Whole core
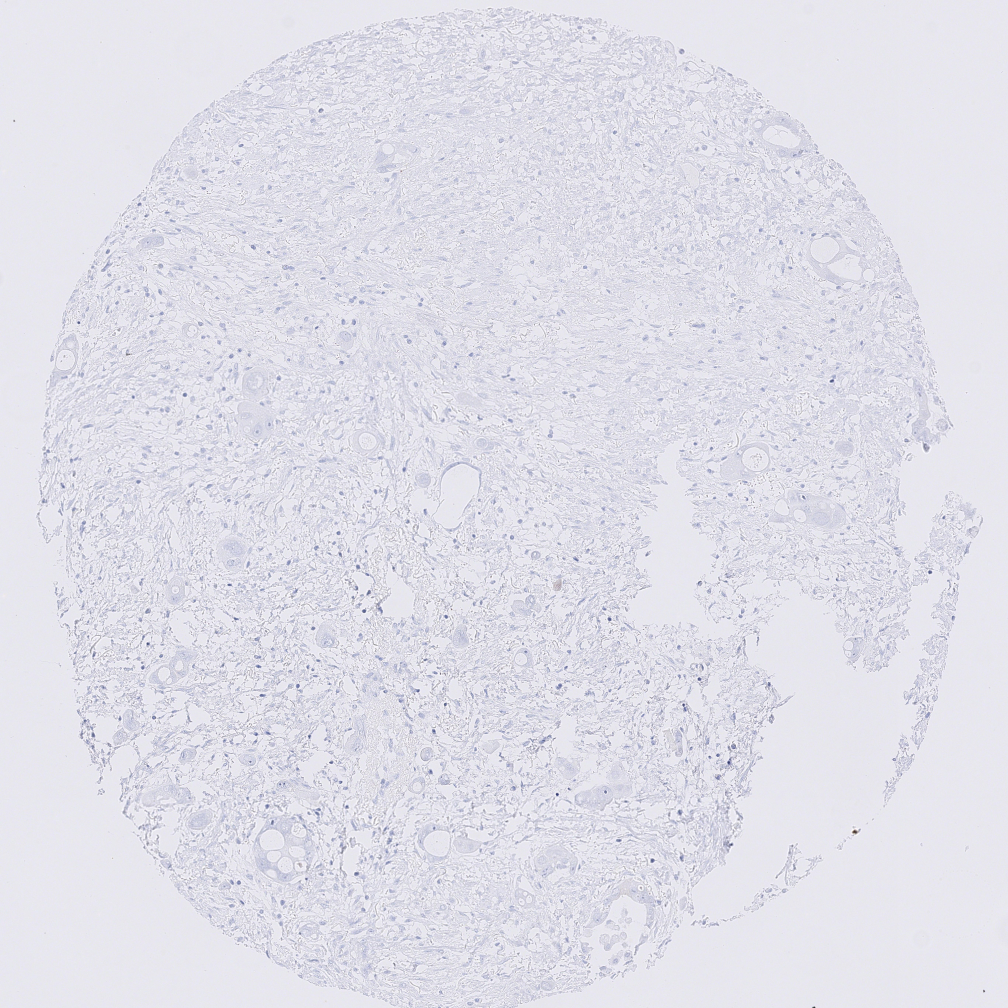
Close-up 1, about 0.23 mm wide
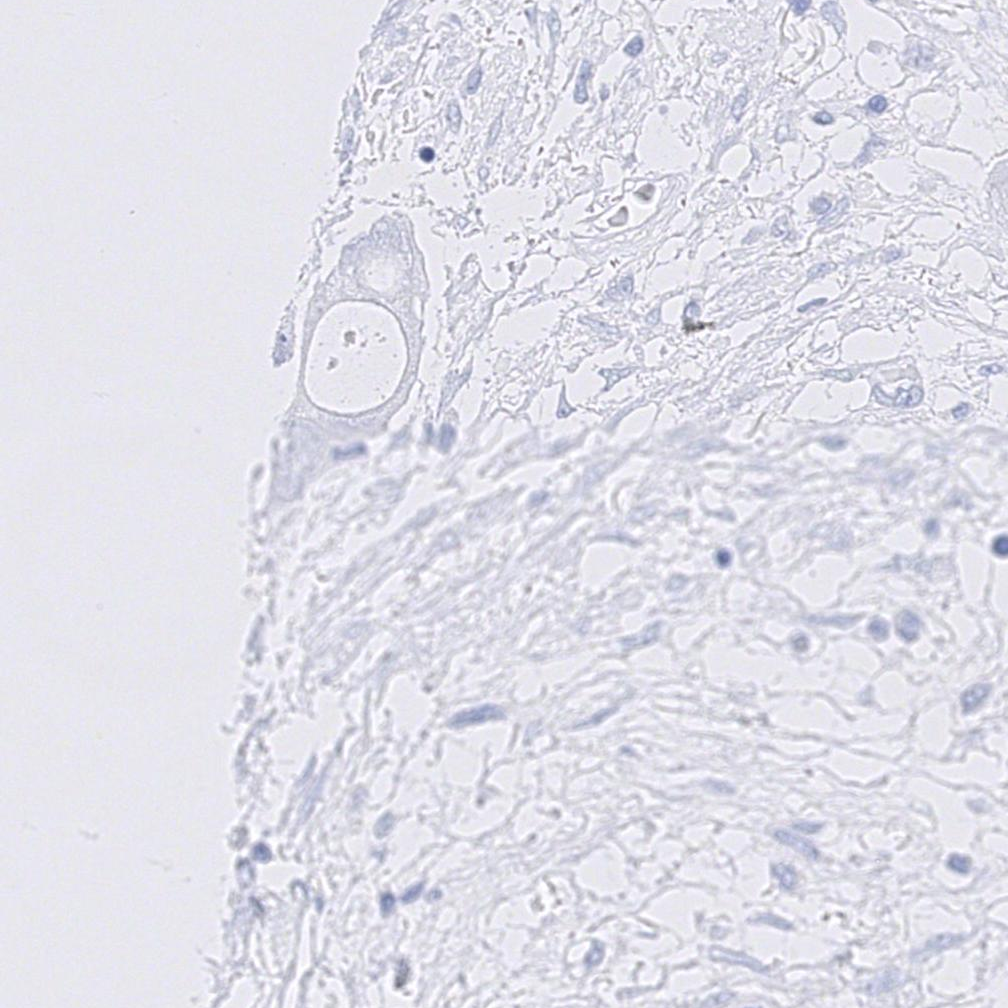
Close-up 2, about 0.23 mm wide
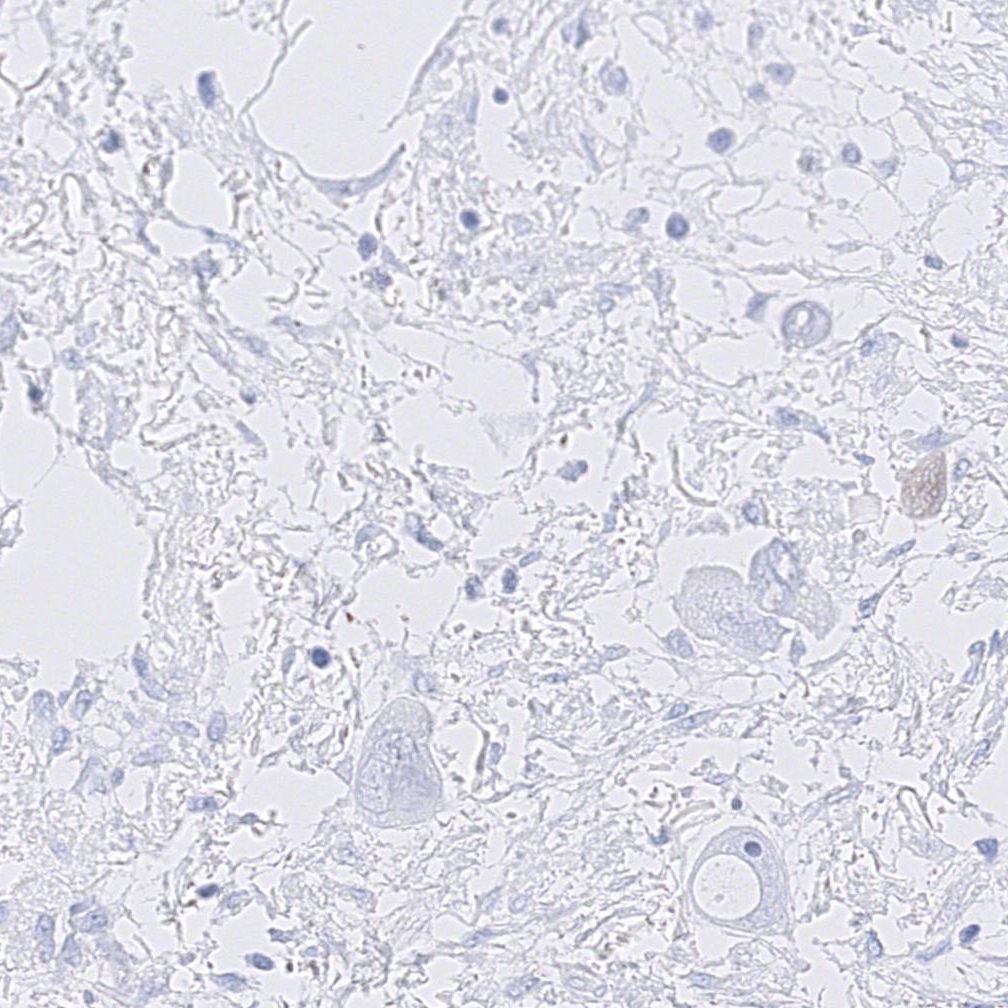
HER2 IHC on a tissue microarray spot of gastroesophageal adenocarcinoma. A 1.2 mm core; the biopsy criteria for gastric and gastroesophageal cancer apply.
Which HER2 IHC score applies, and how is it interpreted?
Score 0, which is negative.